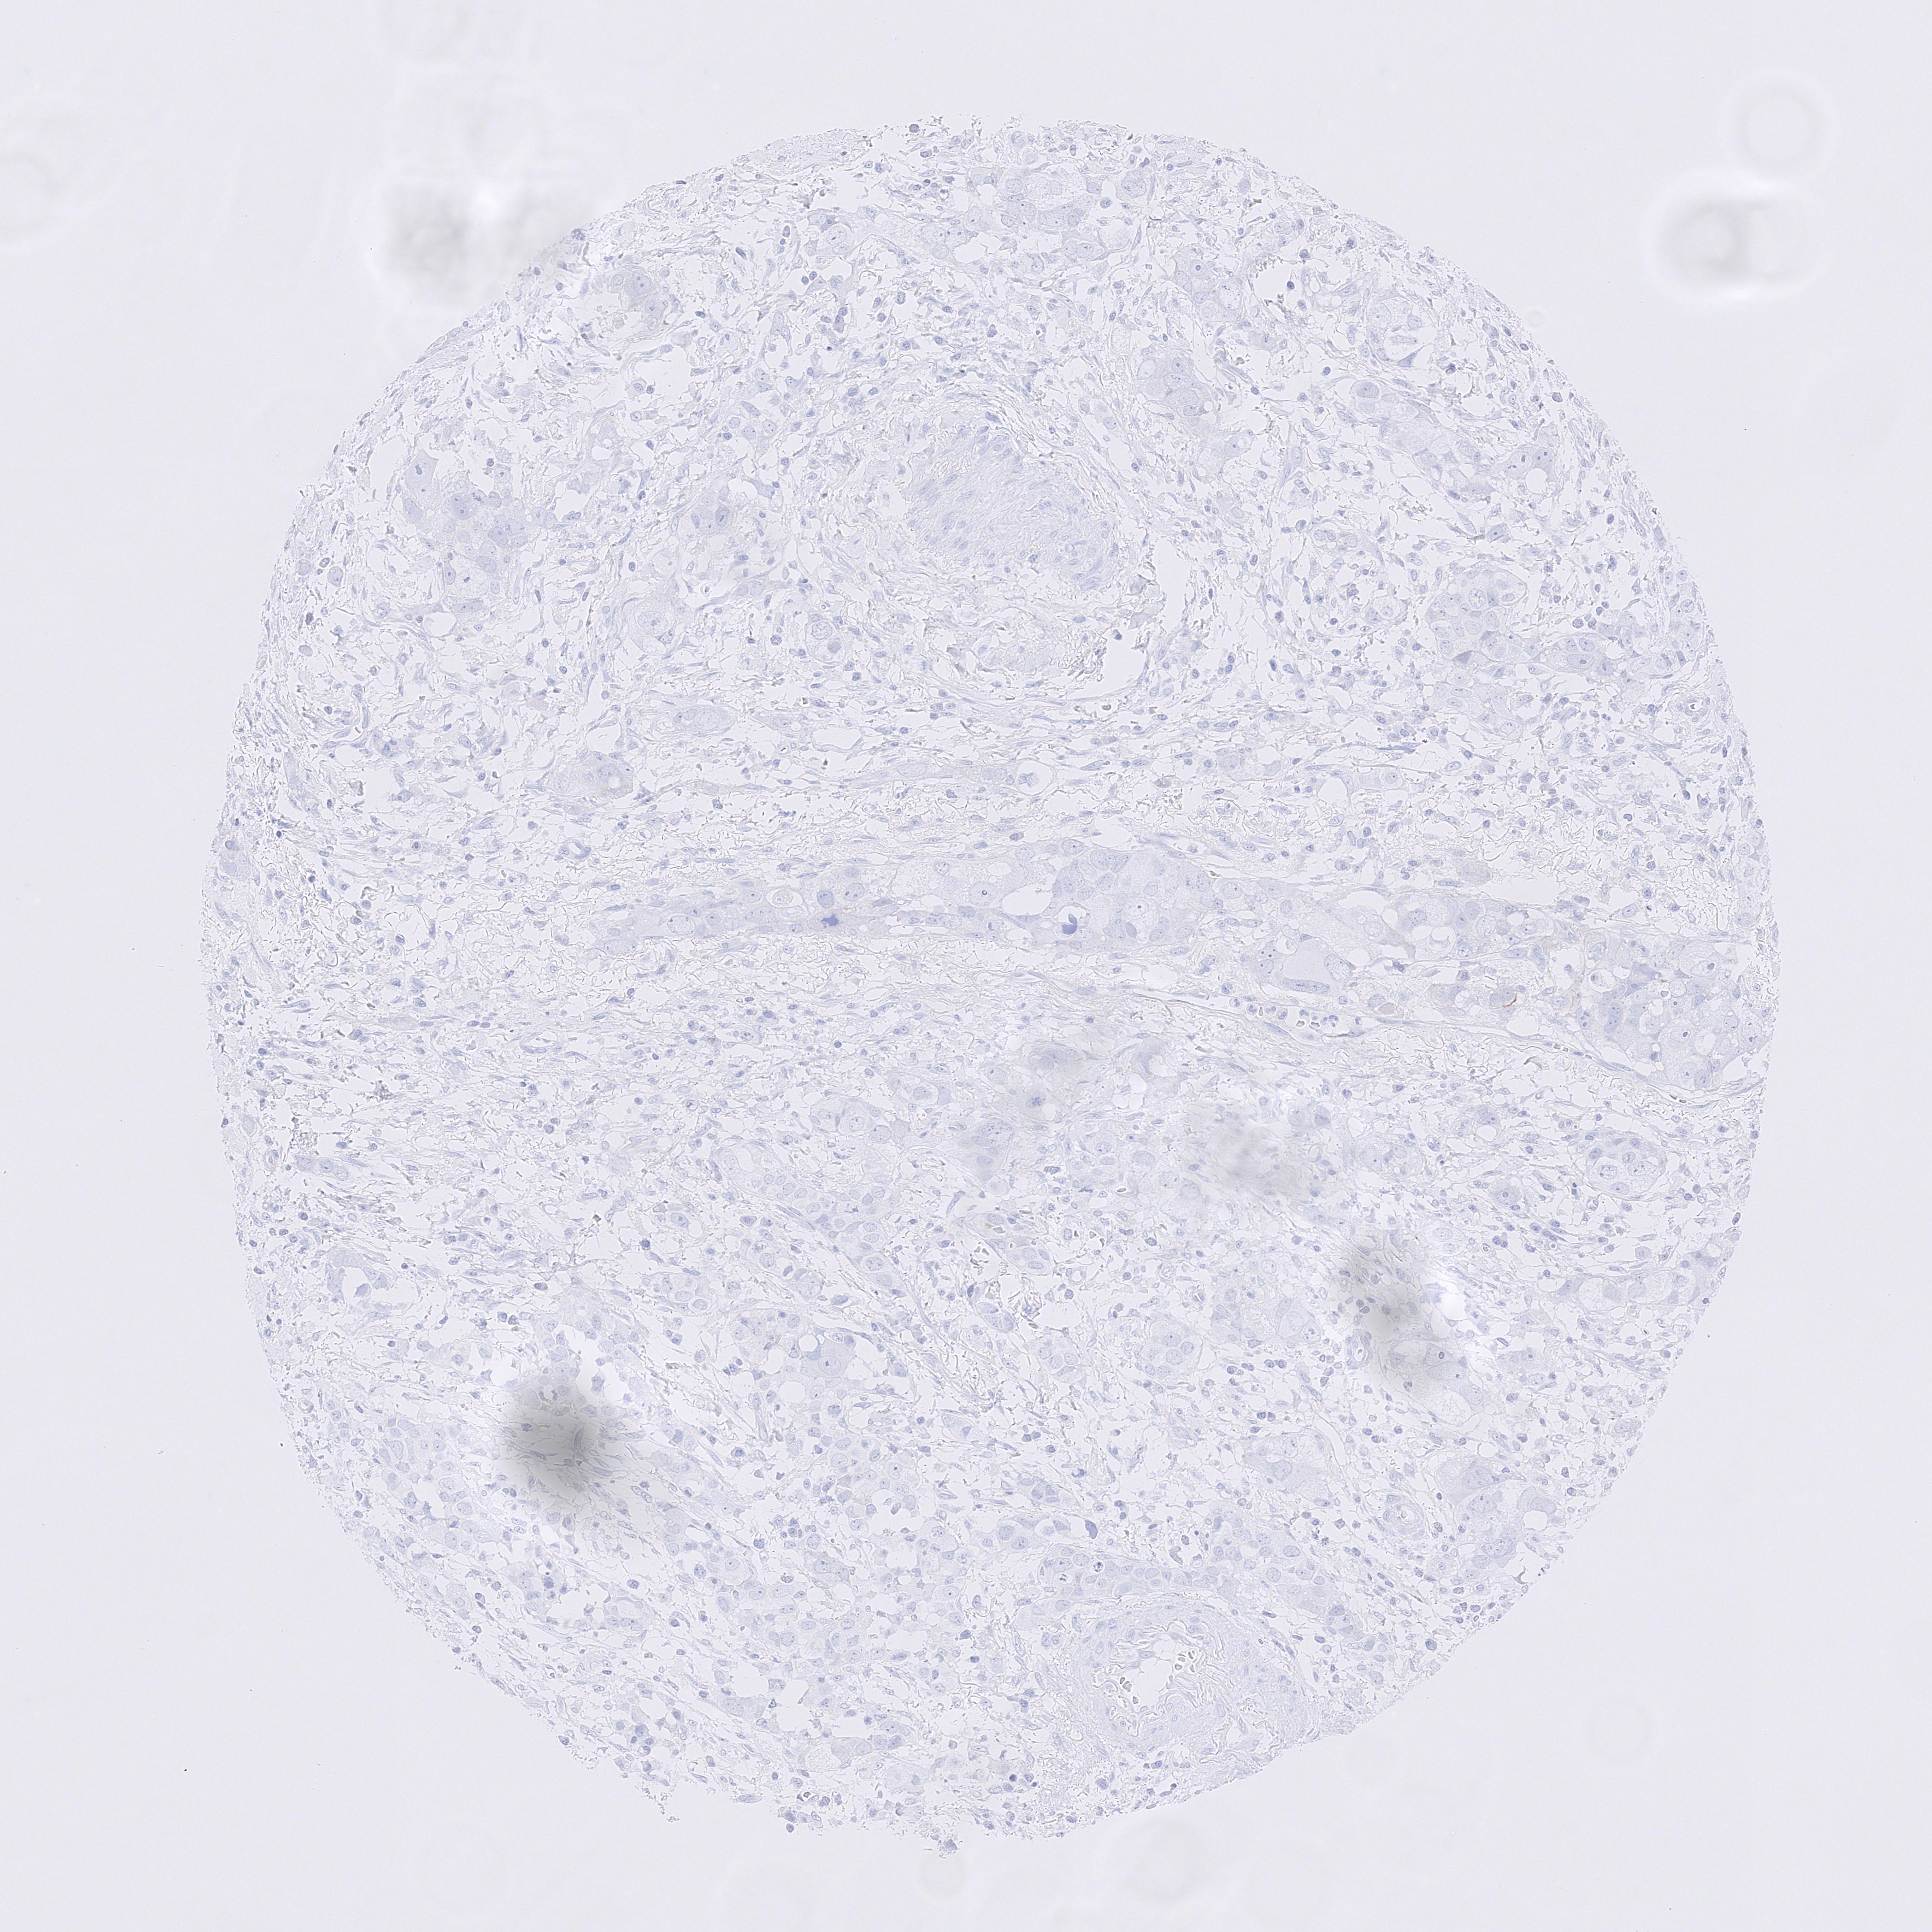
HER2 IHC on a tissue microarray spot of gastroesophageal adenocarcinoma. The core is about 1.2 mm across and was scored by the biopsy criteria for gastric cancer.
IHC score 0, defined as no membrane staining, or staining in fewer than 5 tumor cells. The result is negative.